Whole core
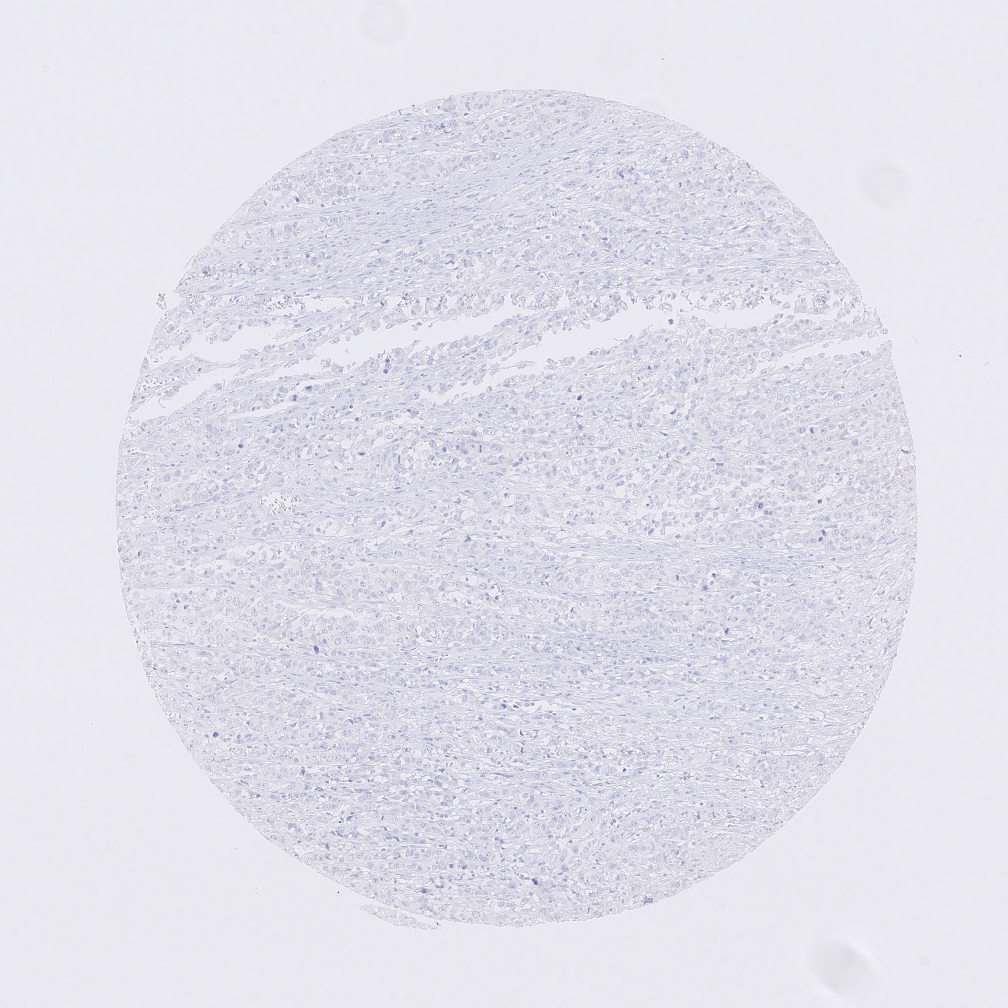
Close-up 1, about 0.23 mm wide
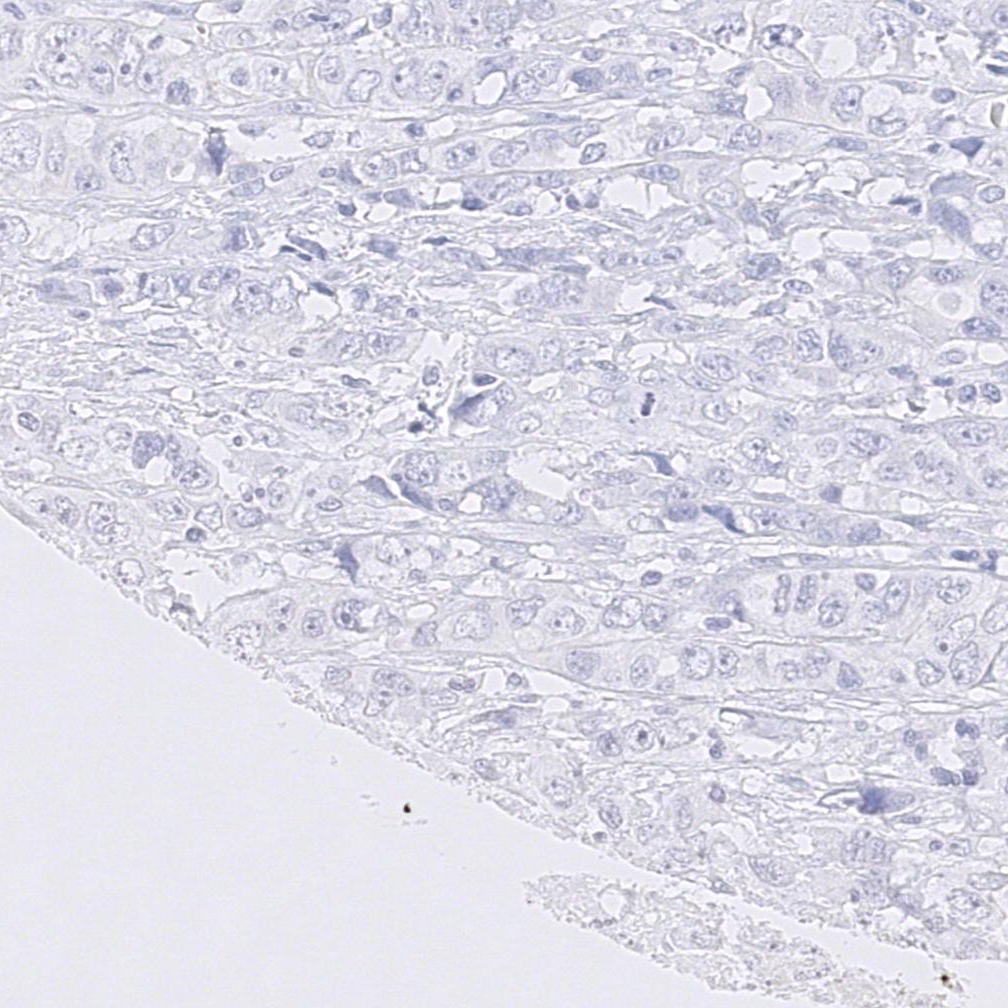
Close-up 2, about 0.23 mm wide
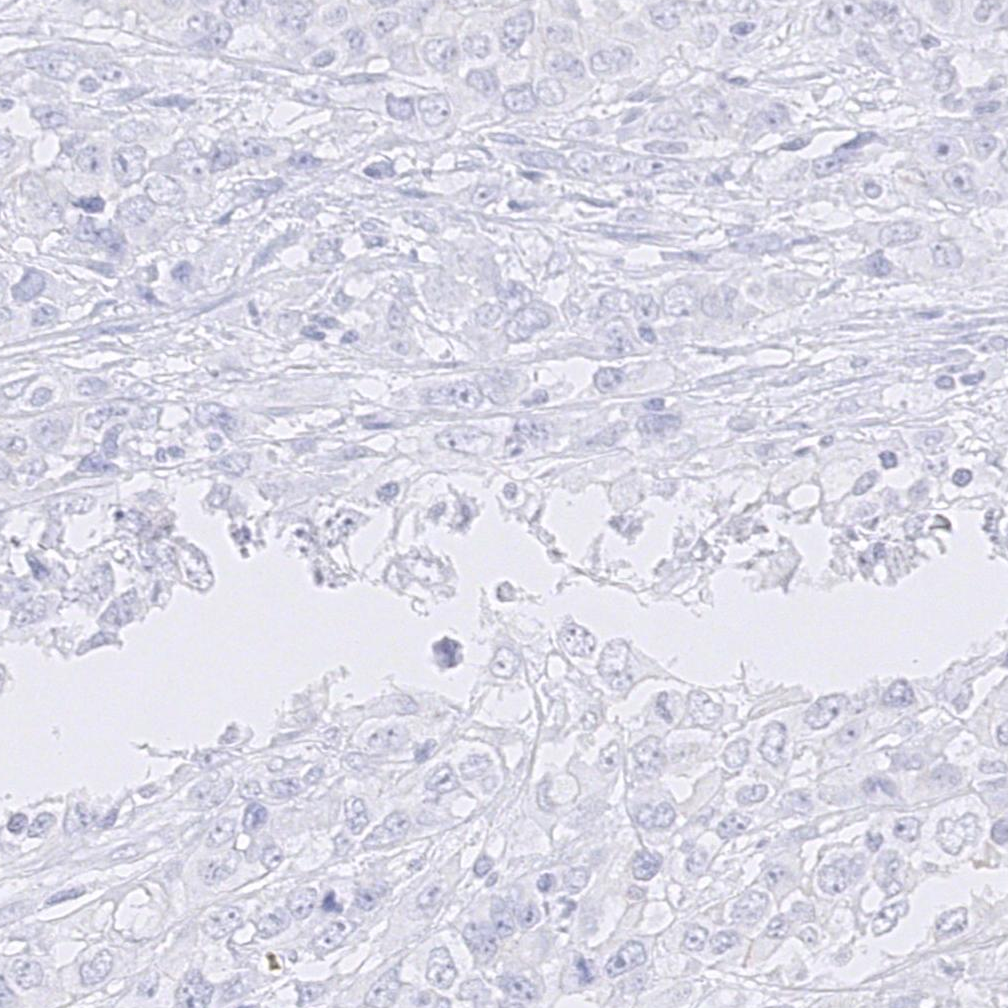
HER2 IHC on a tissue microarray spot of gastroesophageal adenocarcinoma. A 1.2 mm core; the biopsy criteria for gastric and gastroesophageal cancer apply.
HER2 score: 0, negative. This score means no membrane staining, or staining in fewer than 5 tumor cells.